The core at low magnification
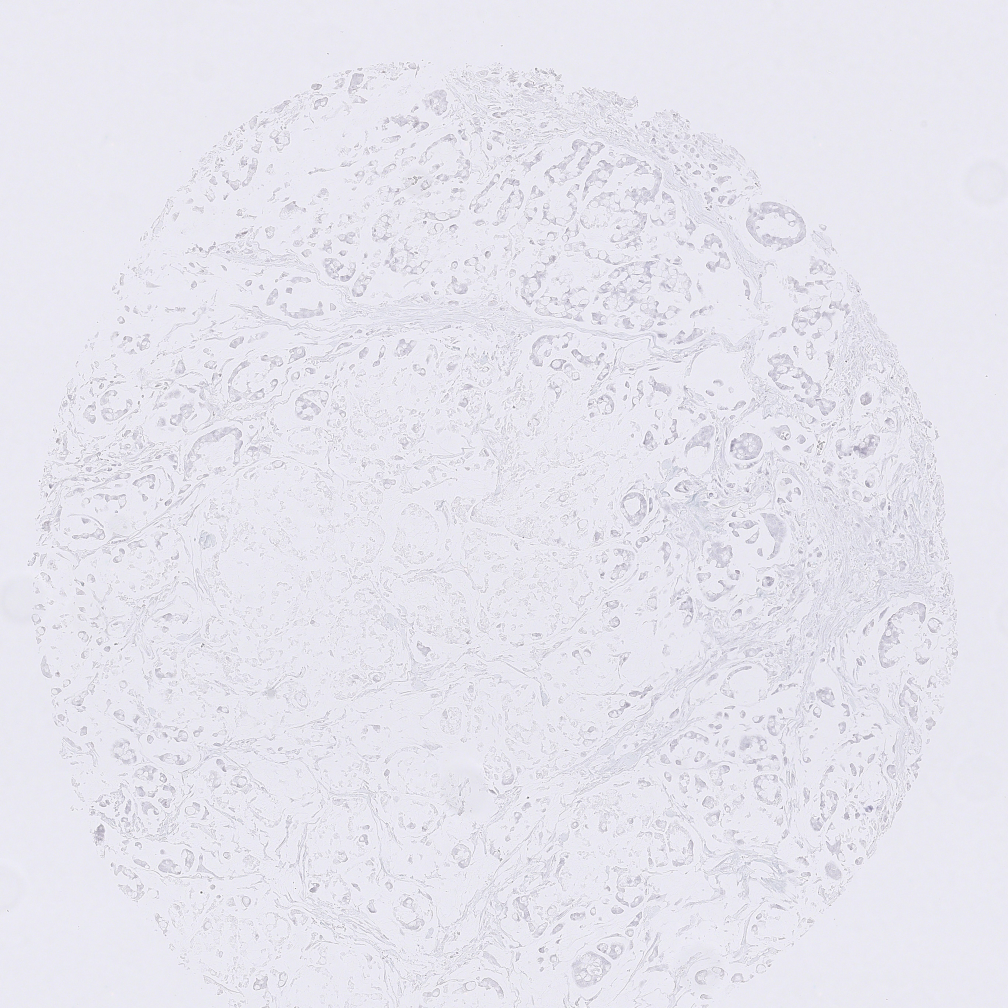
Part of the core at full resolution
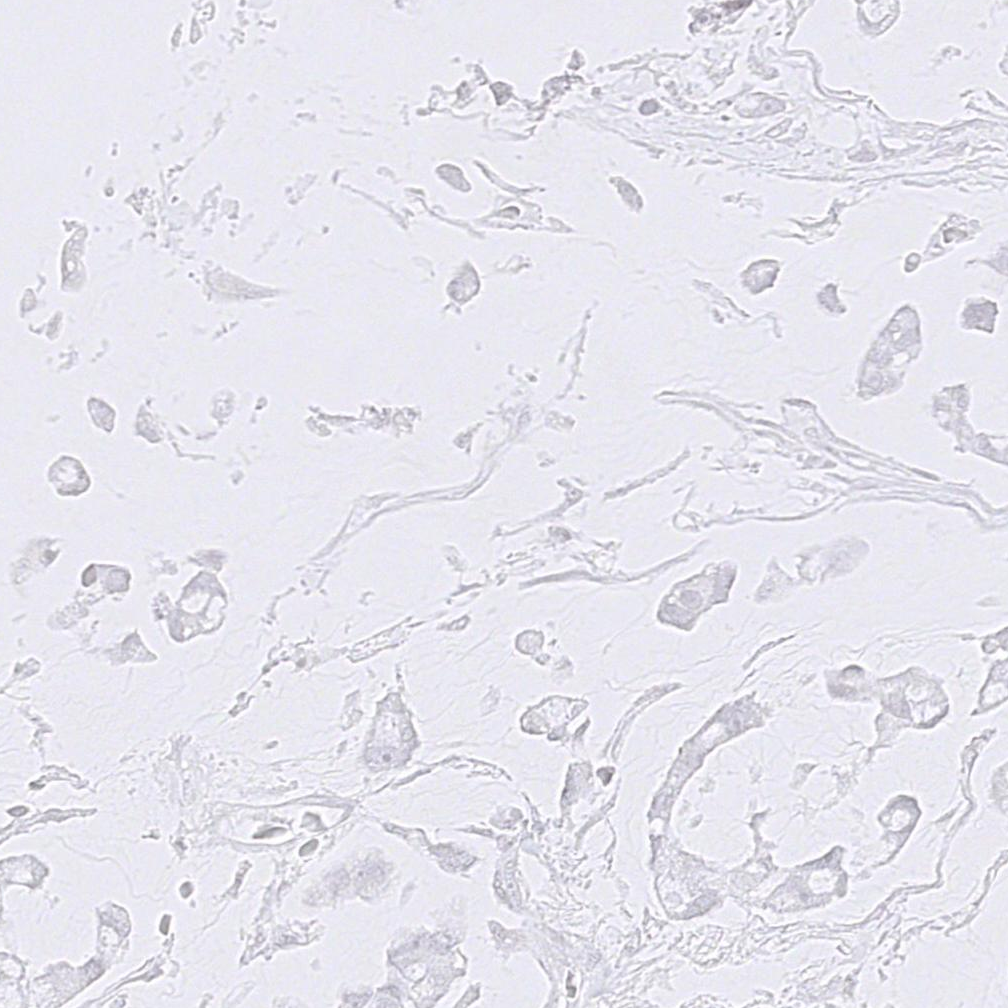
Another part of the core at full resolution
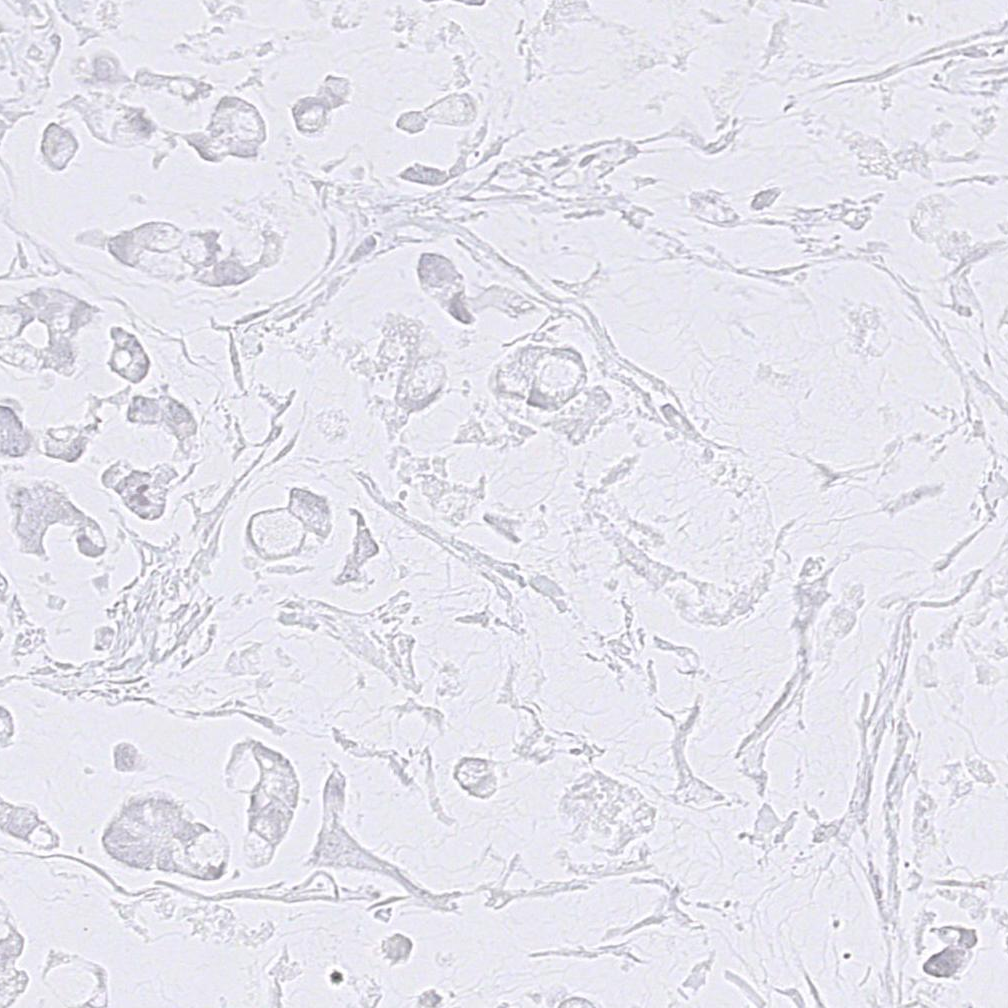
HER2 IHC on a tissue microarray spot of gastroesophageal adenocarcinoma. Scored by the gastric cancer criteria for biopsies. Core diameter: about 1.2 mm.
IHC score: 0
Interpretation: negative